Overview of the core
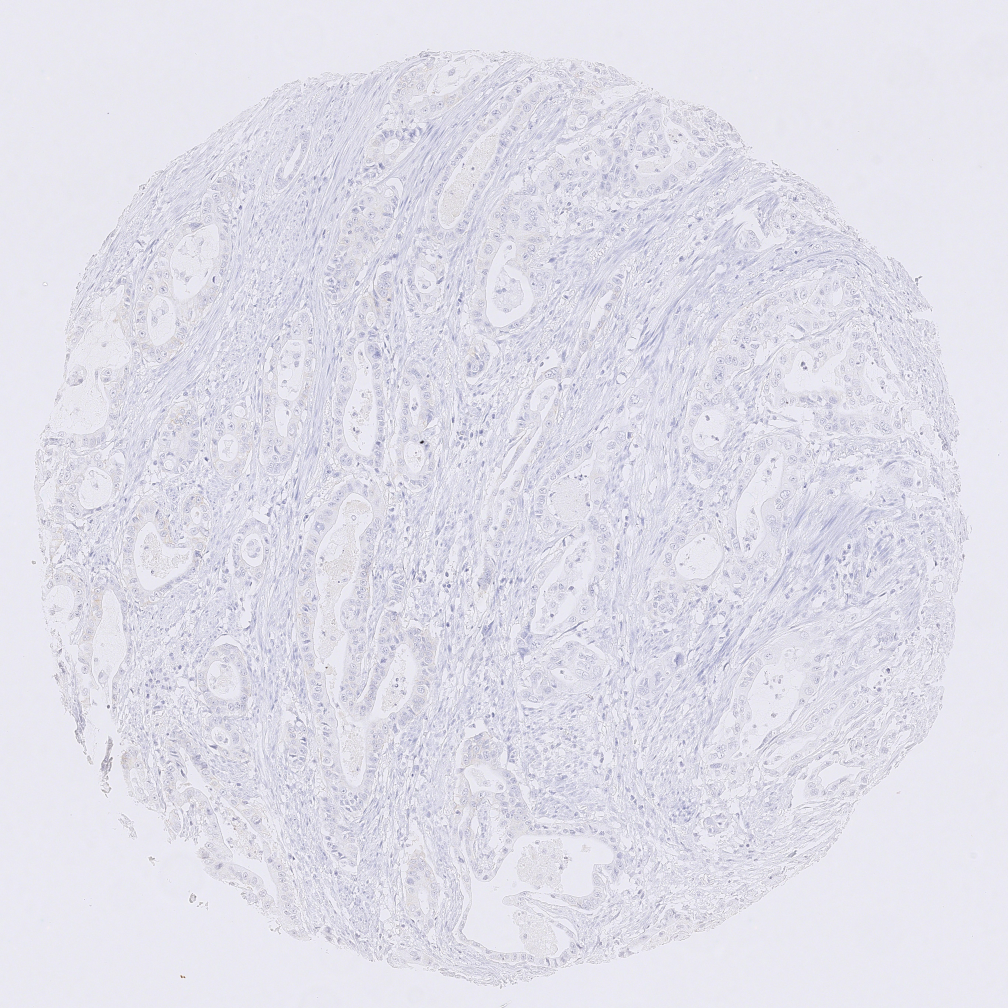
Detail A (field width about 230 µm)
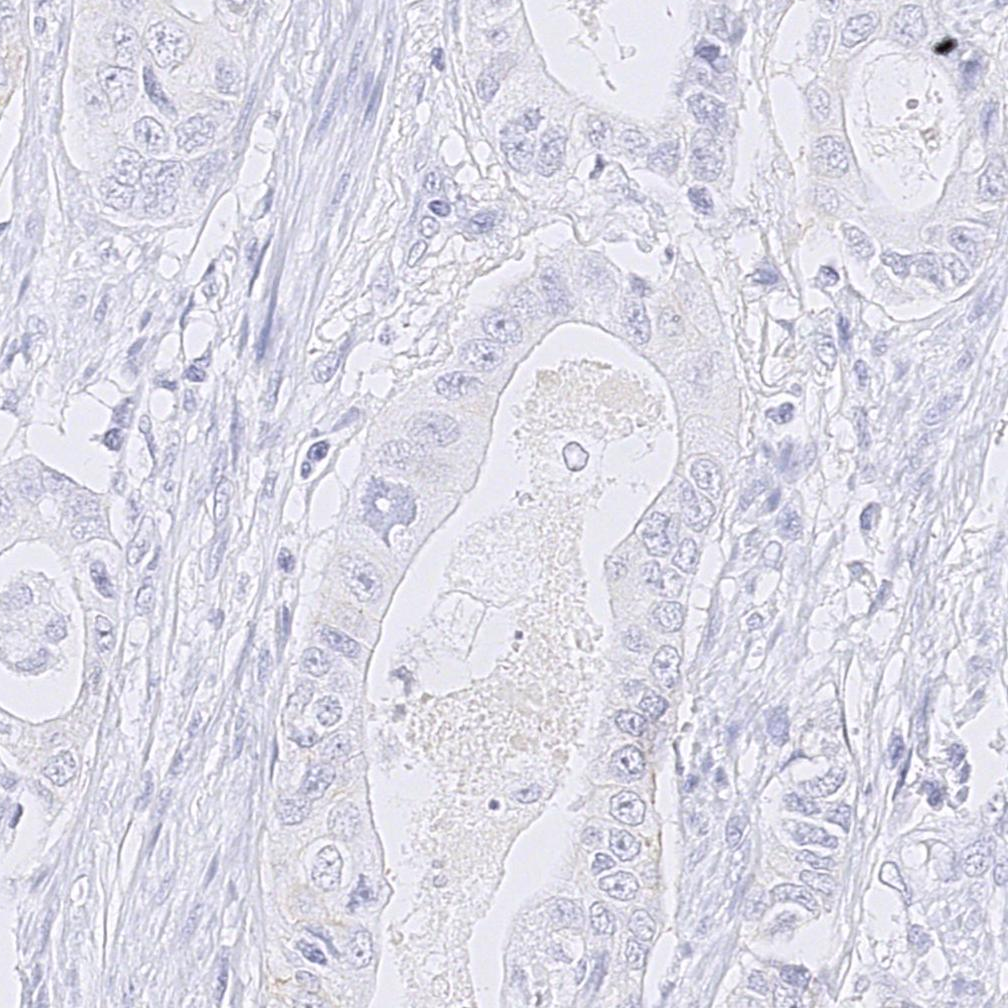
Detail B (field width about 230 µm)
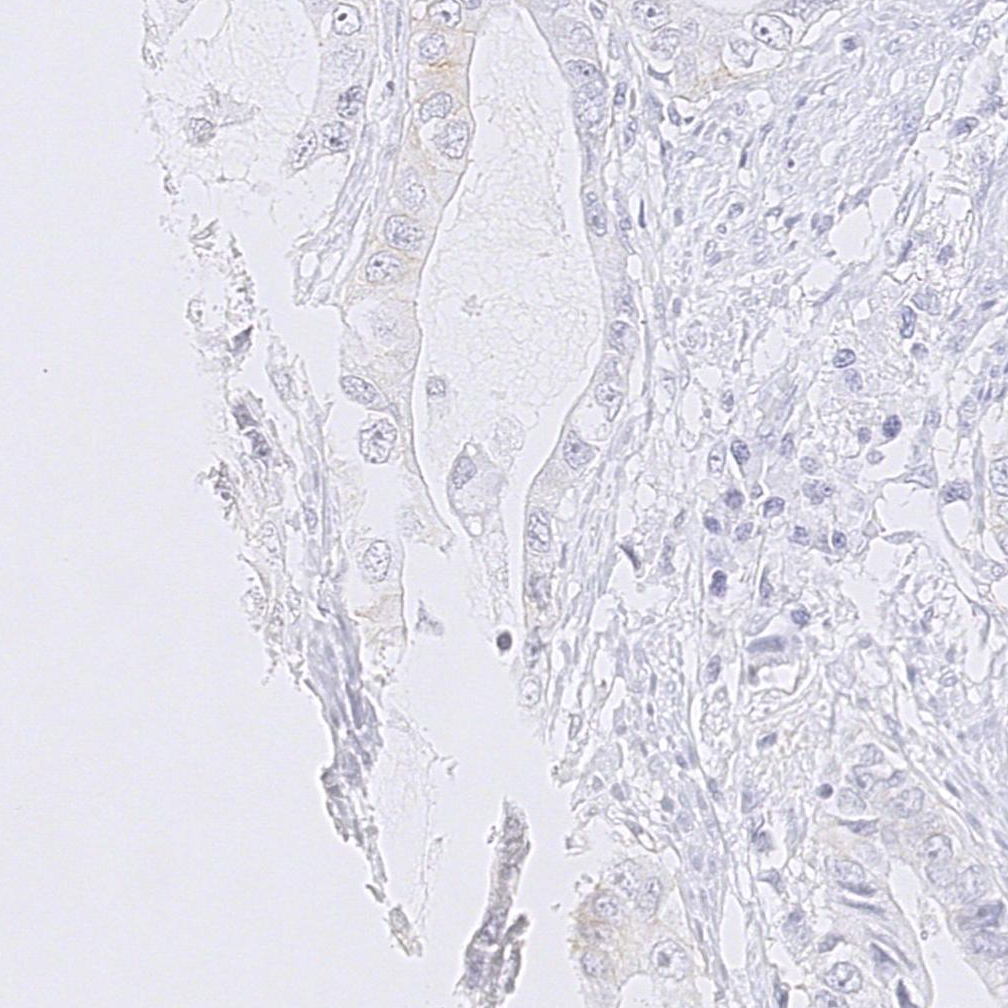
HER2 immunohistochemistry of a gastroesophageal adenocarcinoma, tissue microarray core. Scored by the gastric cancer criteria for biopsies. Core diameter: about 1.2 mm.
HER2 score: 0
Interpretation: negative